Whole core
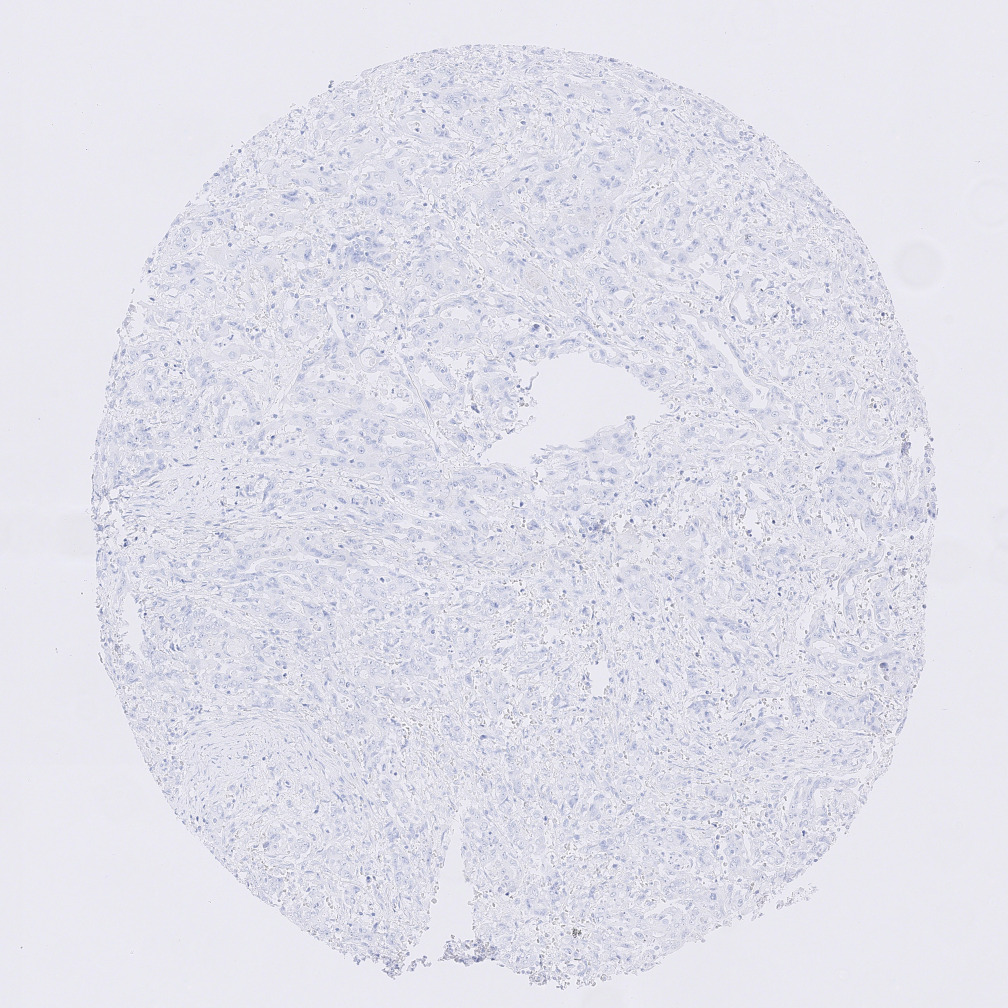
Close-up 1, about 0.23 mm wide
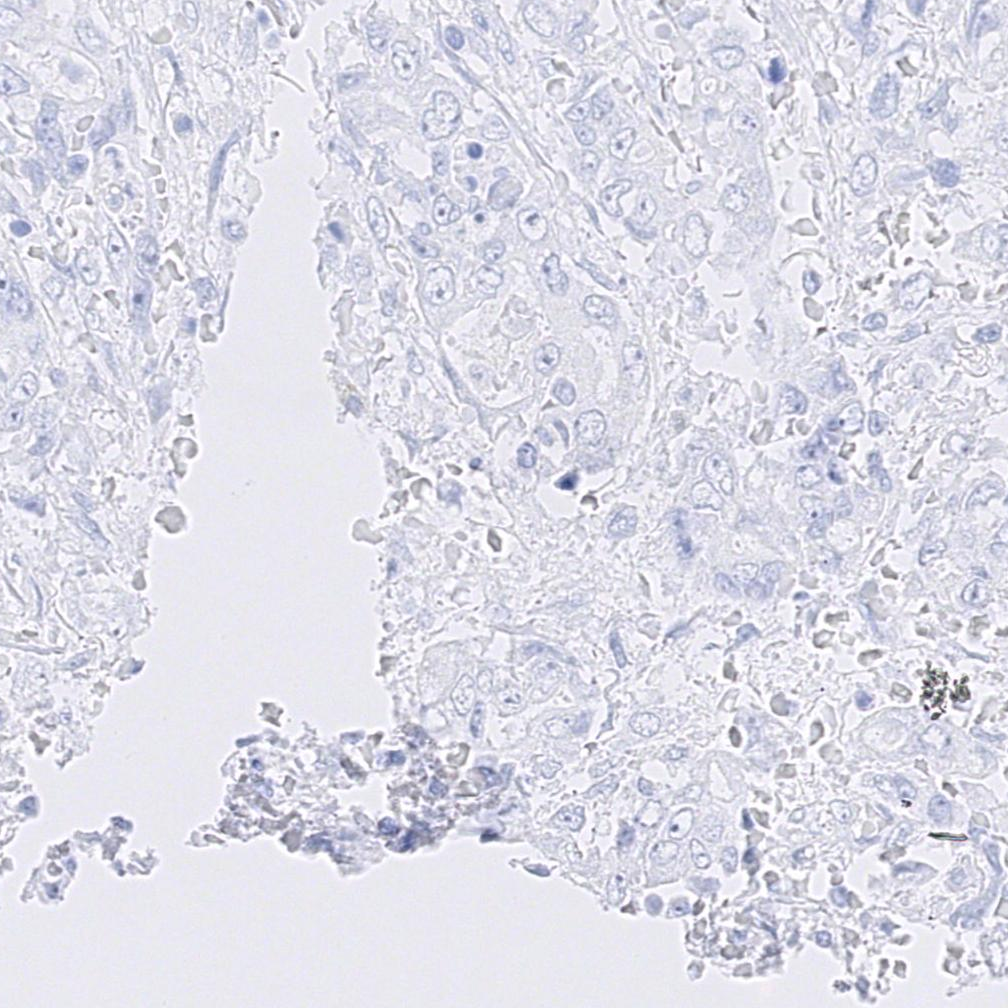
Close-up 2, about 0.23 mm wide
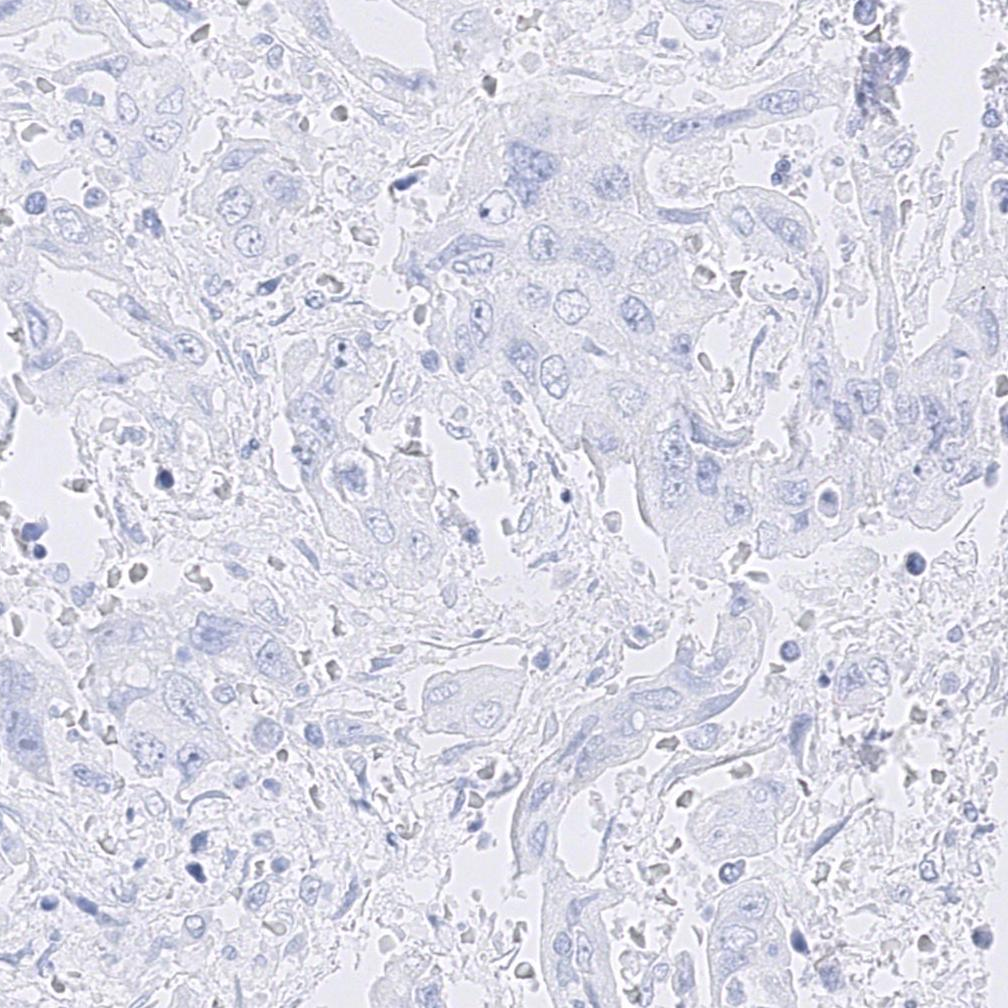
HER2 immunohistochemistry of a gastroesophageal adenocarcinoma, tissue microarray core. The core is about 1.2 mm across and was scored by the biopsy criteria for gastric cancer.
IHC score: 0, negative. This score means no membrane staining, or staining in fewer than 5 tumor cells.